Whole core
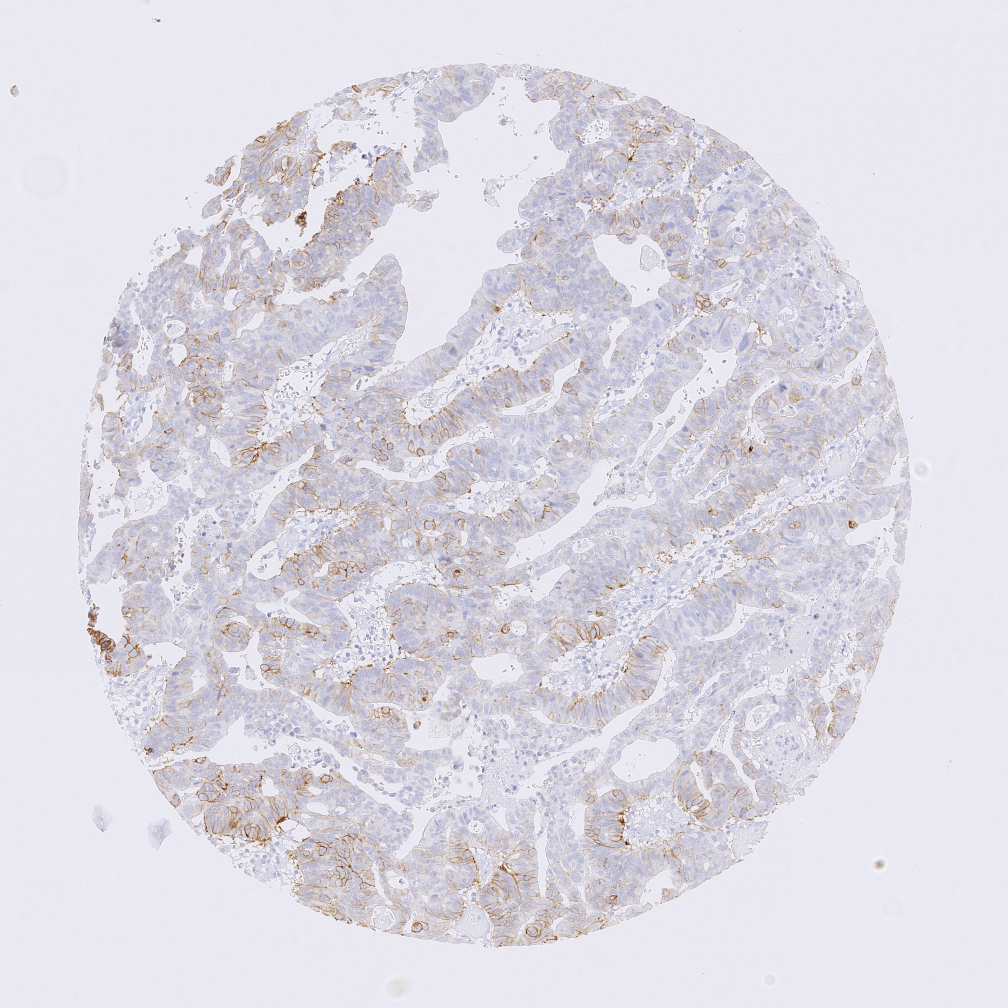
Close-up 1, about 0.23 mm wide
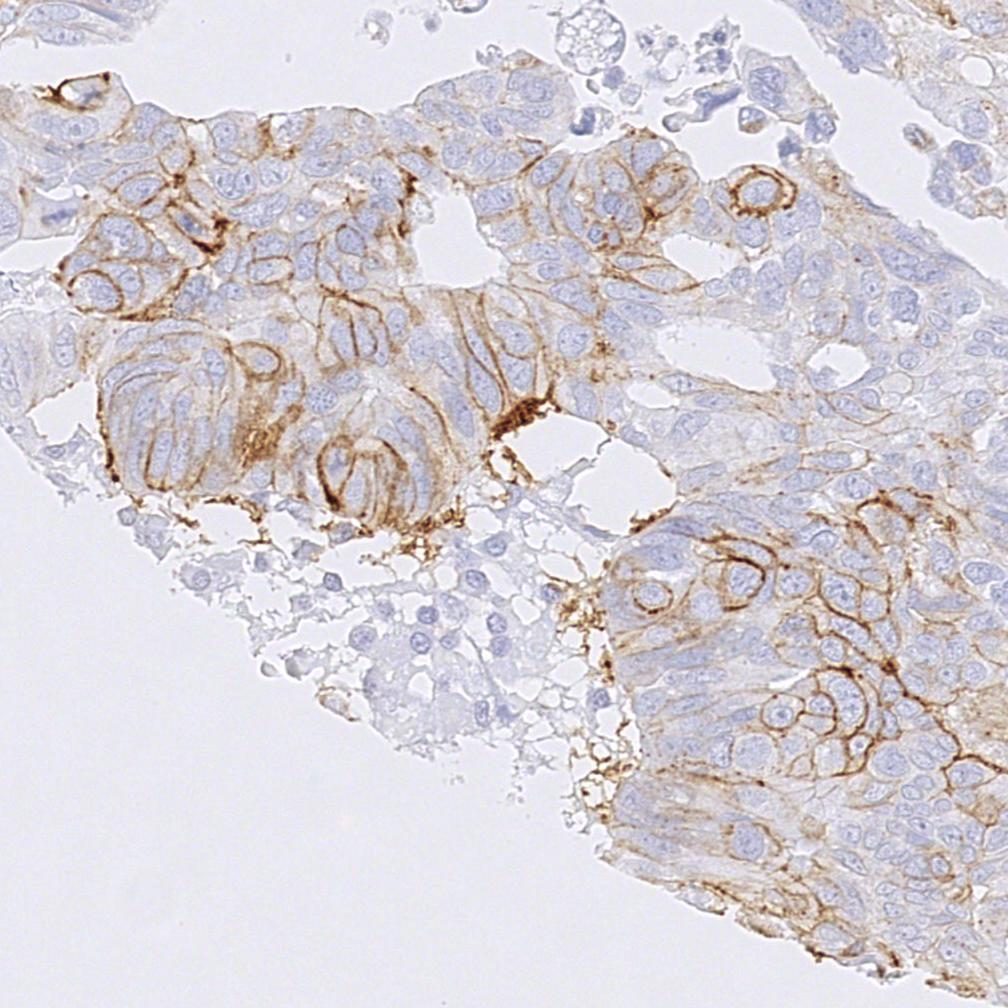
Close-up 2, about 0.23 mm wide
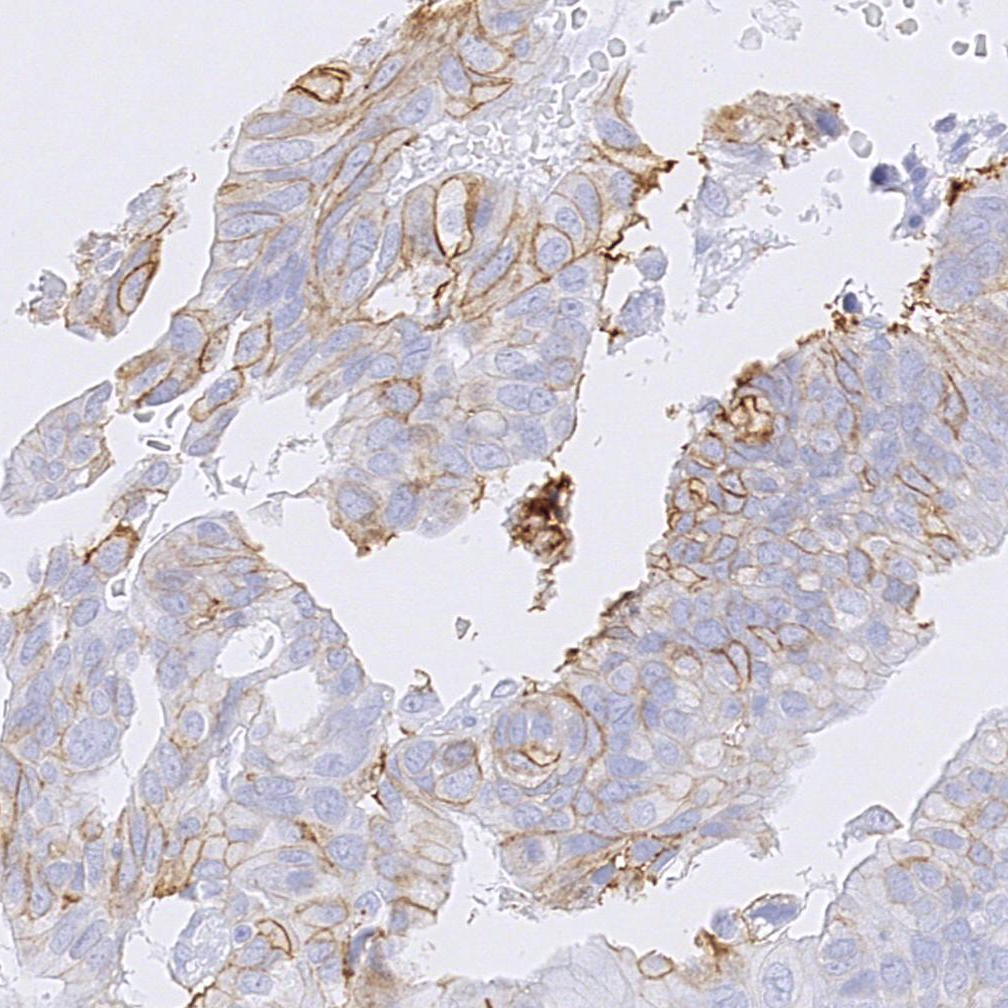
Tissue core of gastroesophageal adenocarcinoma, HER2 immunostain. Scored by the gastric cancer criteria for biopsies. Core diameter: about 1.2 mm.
HER2 IHC score: 2+
Interpretation: equivocal. In situ hybridization is needed.
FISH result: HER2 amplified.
IHC 2+ with this result gives a final HER2 status of positive.